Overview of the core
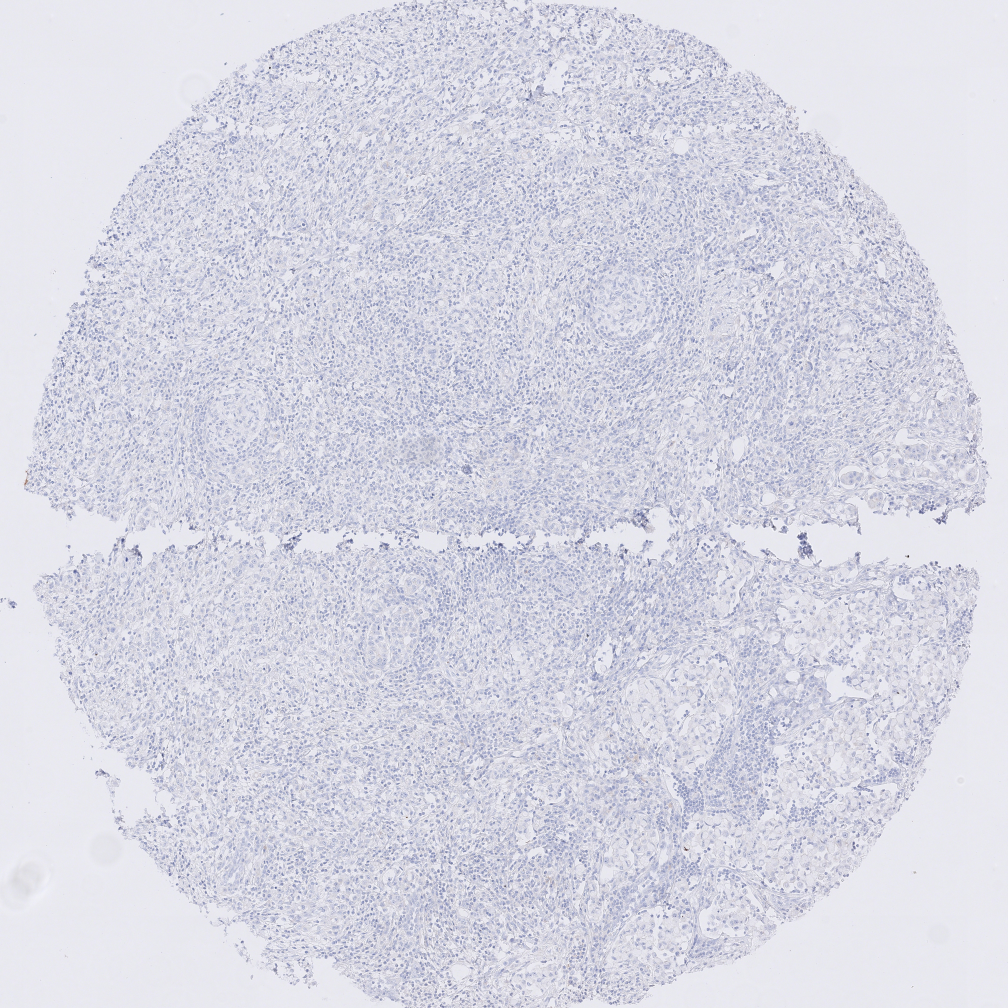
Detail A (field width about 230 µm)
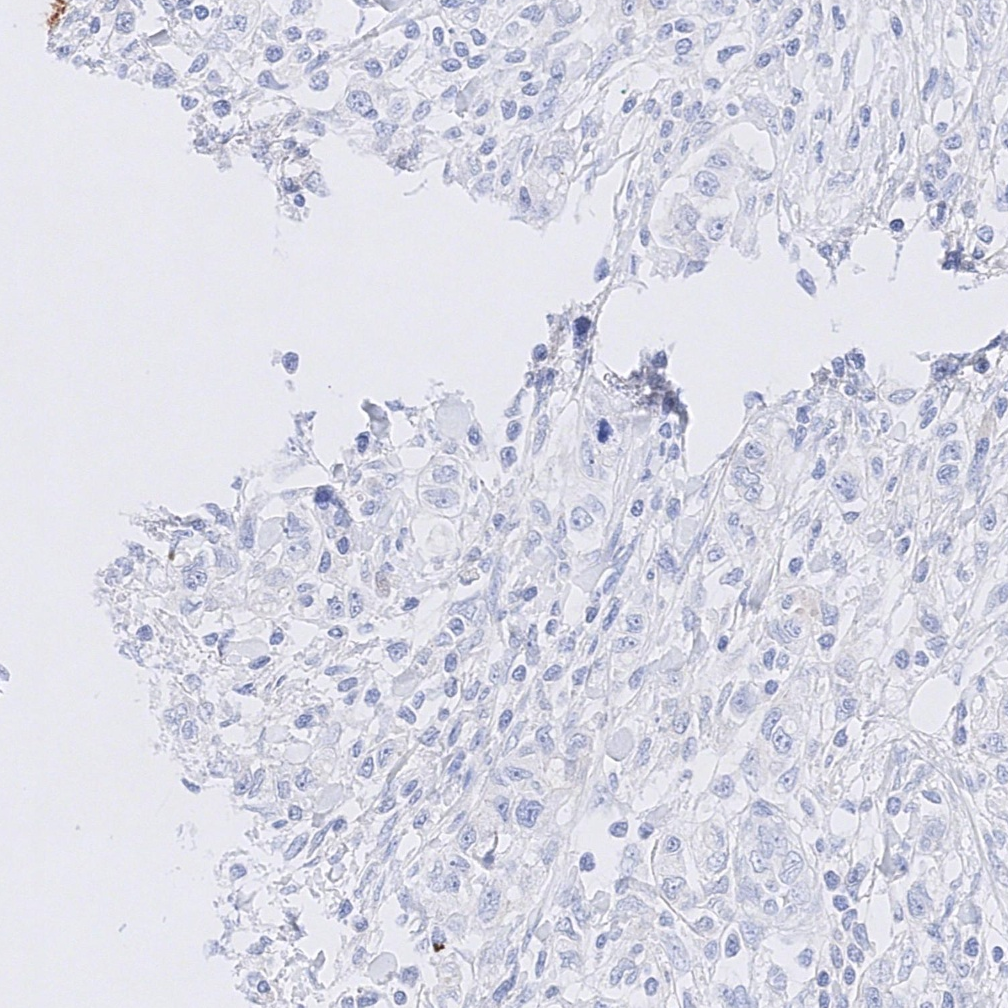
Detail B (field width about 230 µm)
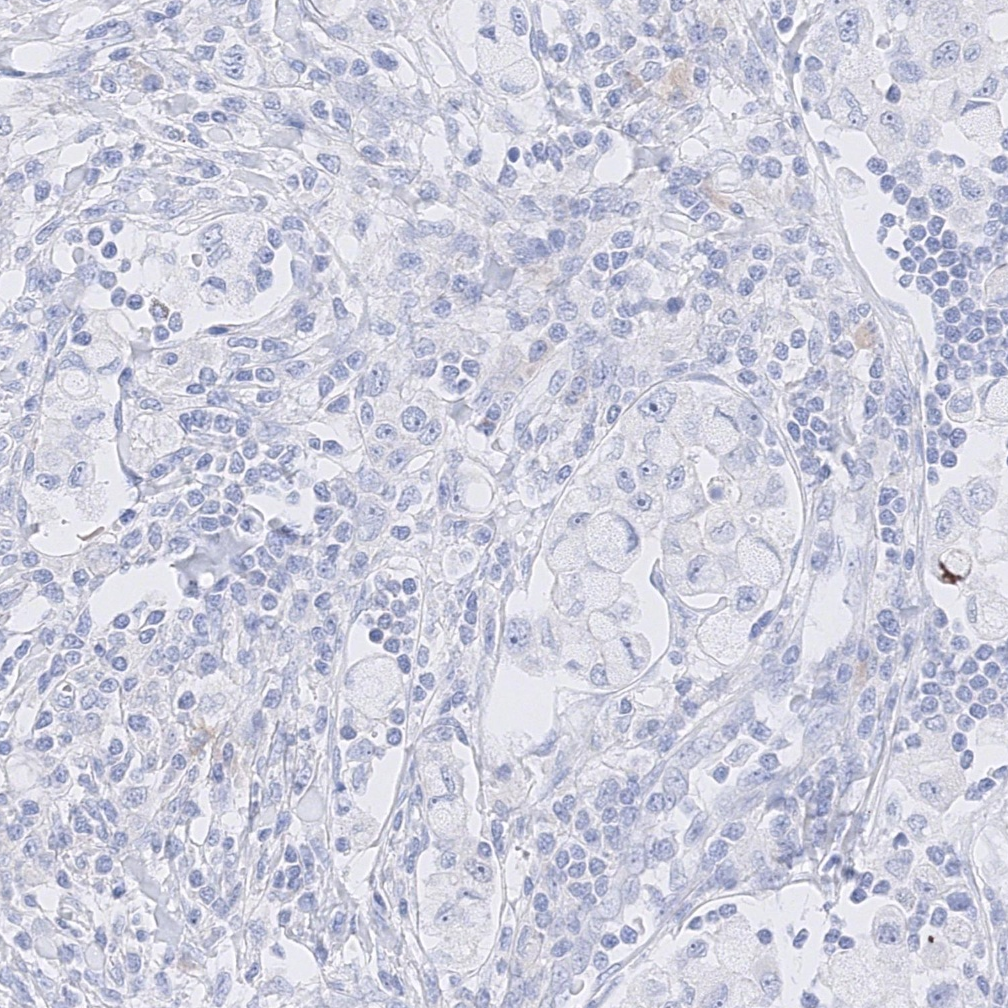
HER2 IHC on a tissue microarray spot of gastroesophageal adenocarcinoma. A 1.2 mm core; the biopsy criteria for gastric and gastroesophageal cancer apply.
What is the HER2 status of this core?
HER2 status: negative.